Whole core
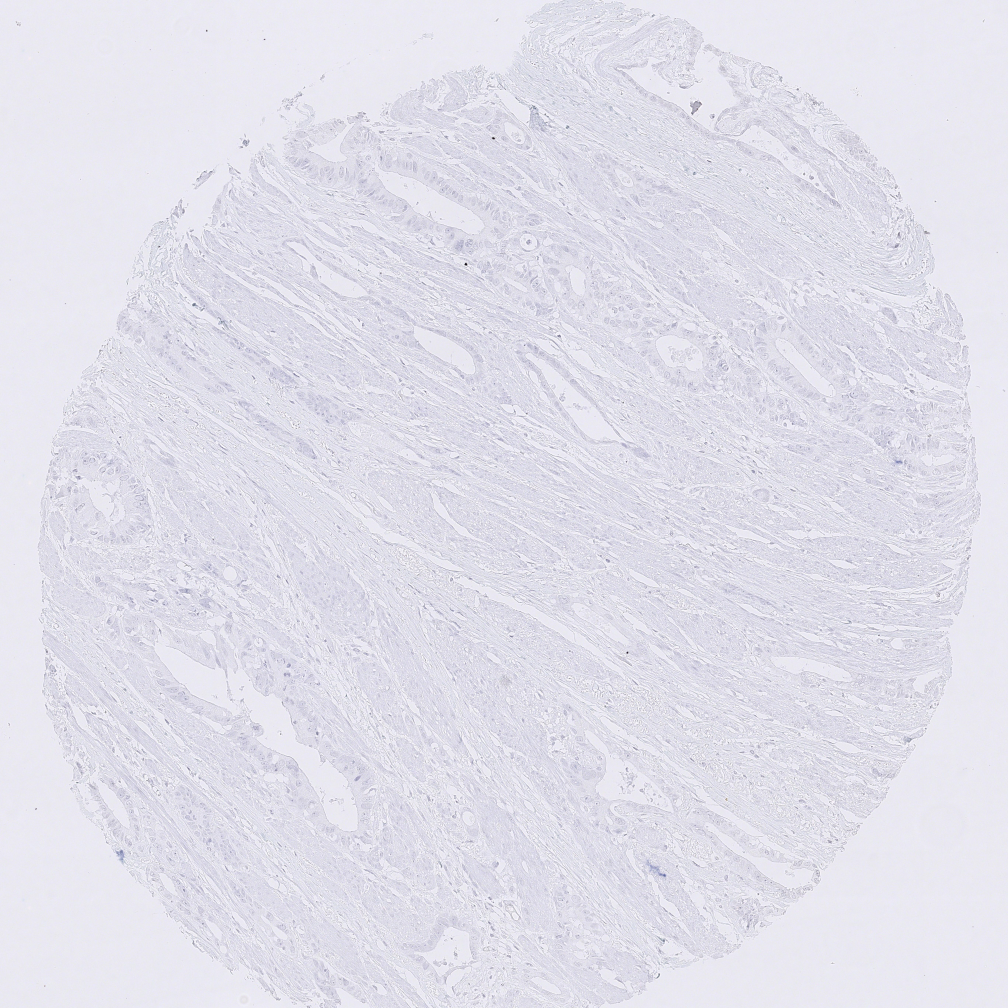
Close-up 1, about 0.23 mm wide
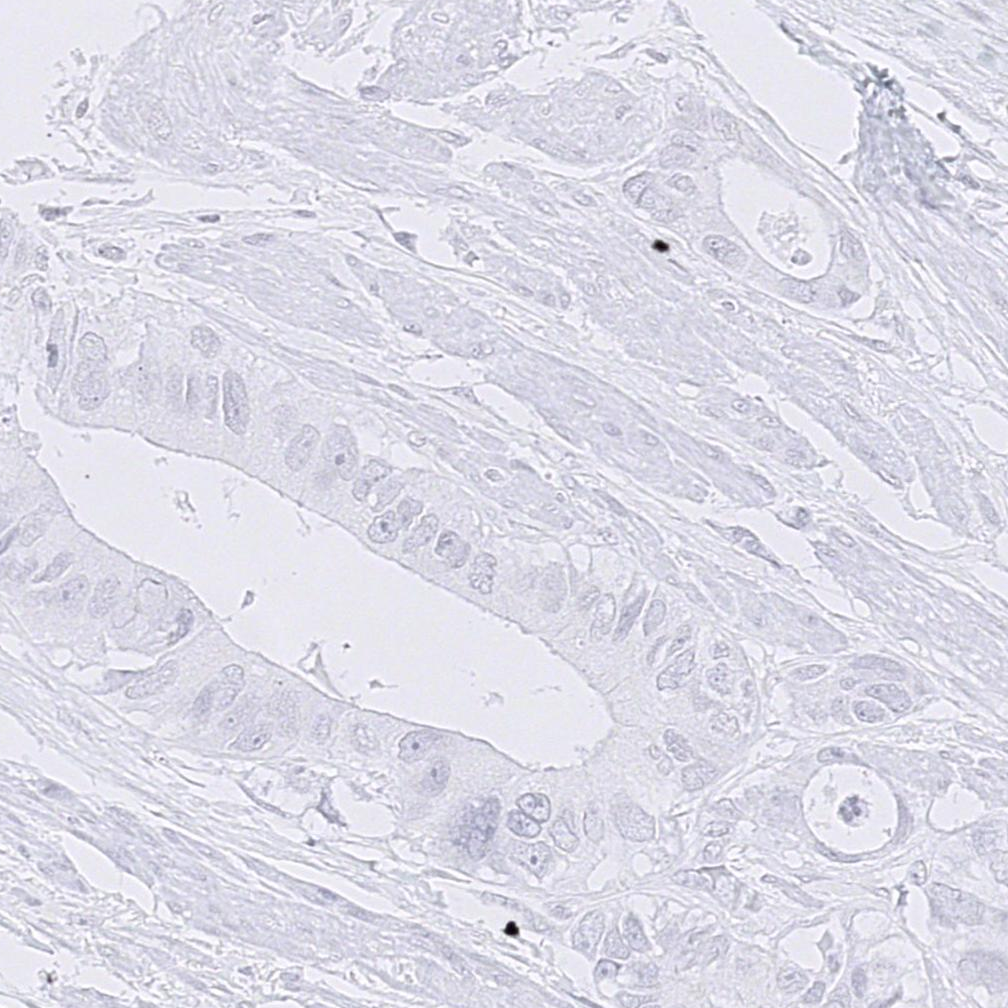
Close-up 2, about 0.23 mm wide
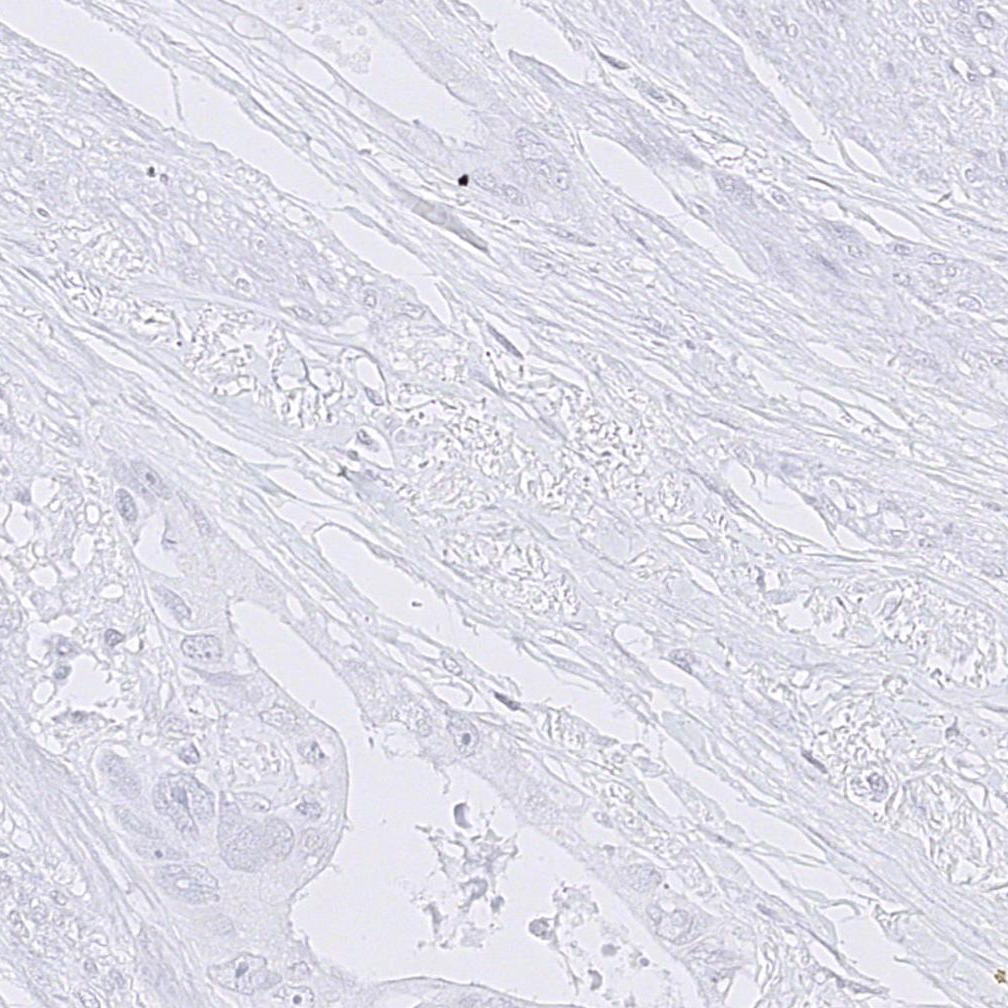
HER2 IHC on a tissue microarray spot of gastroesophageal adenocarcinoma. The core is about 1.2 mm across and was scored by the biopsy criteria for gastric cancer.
HER2 IHC score: 0
Interpretation: negative